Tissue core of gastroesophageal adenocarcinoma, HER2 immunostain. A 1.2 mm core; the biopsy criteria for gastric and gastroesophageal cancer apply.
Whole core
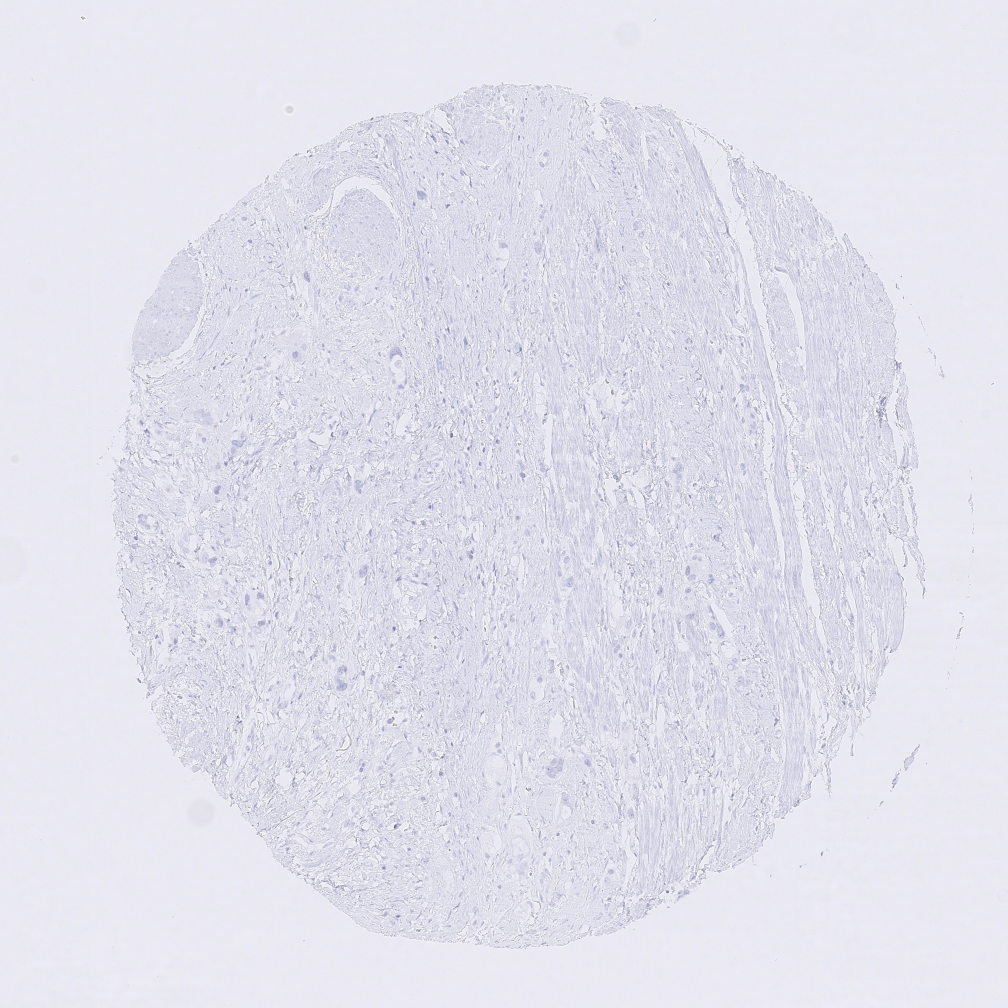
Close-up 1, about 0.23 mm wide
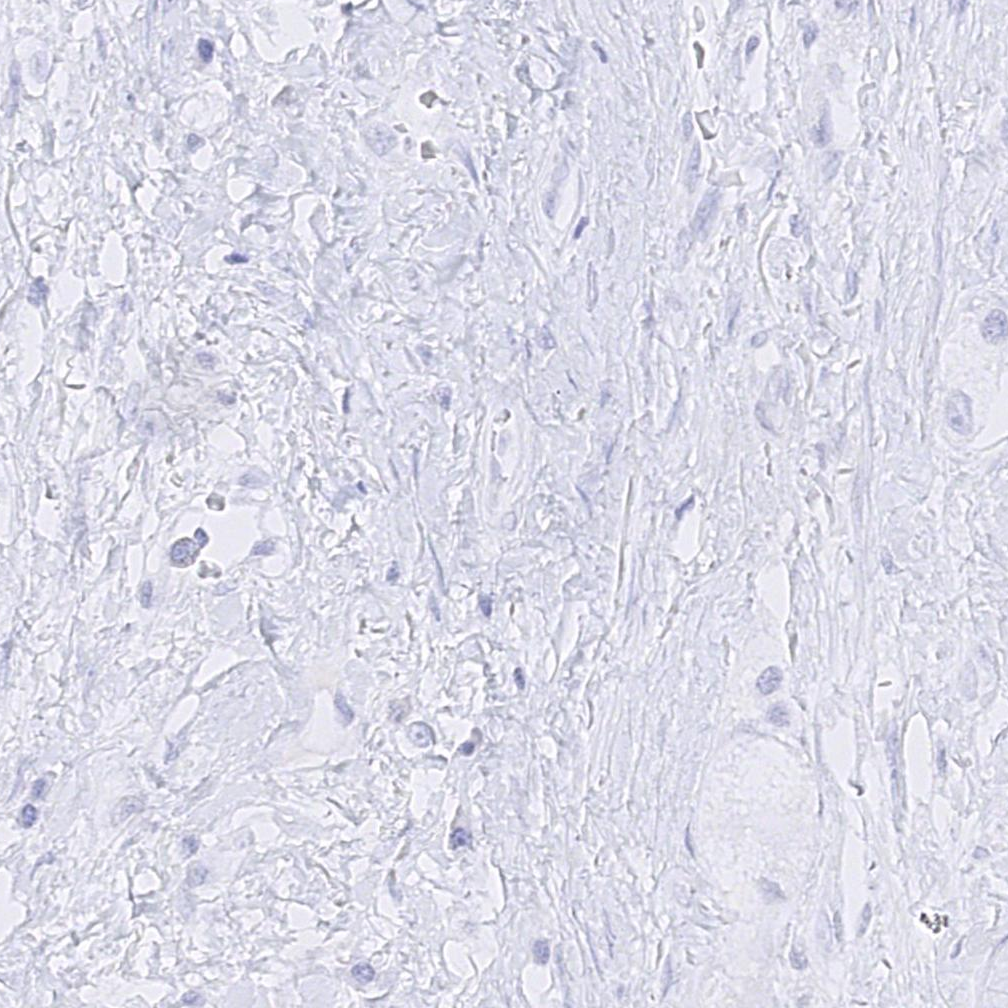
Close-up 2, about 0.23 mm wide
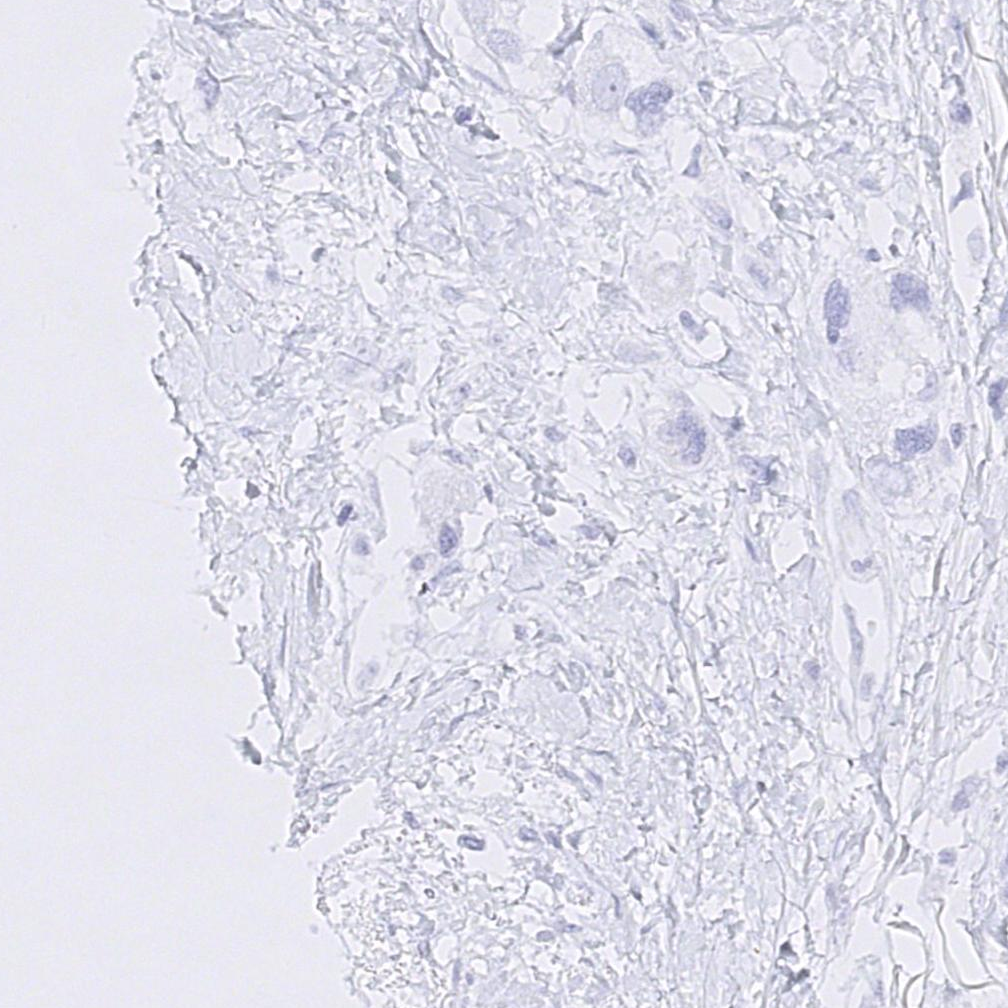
HER2 score: 0 (negative).